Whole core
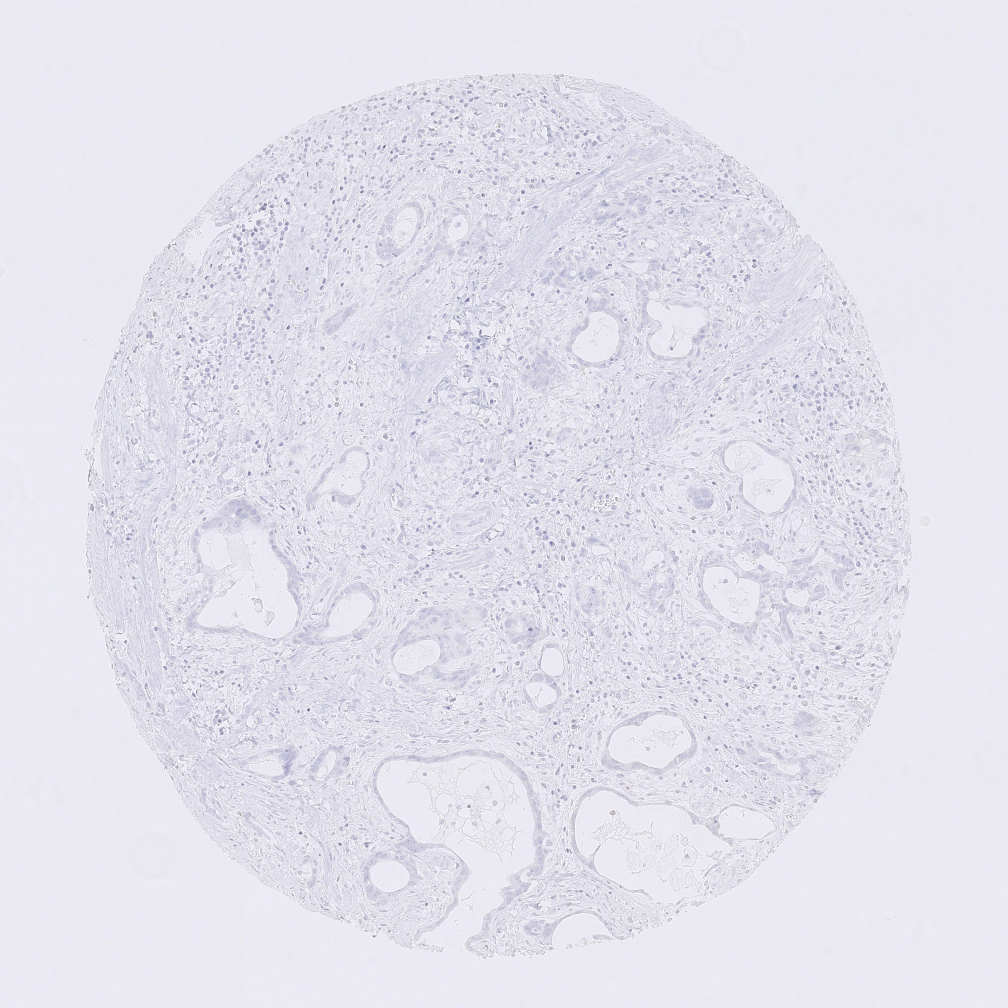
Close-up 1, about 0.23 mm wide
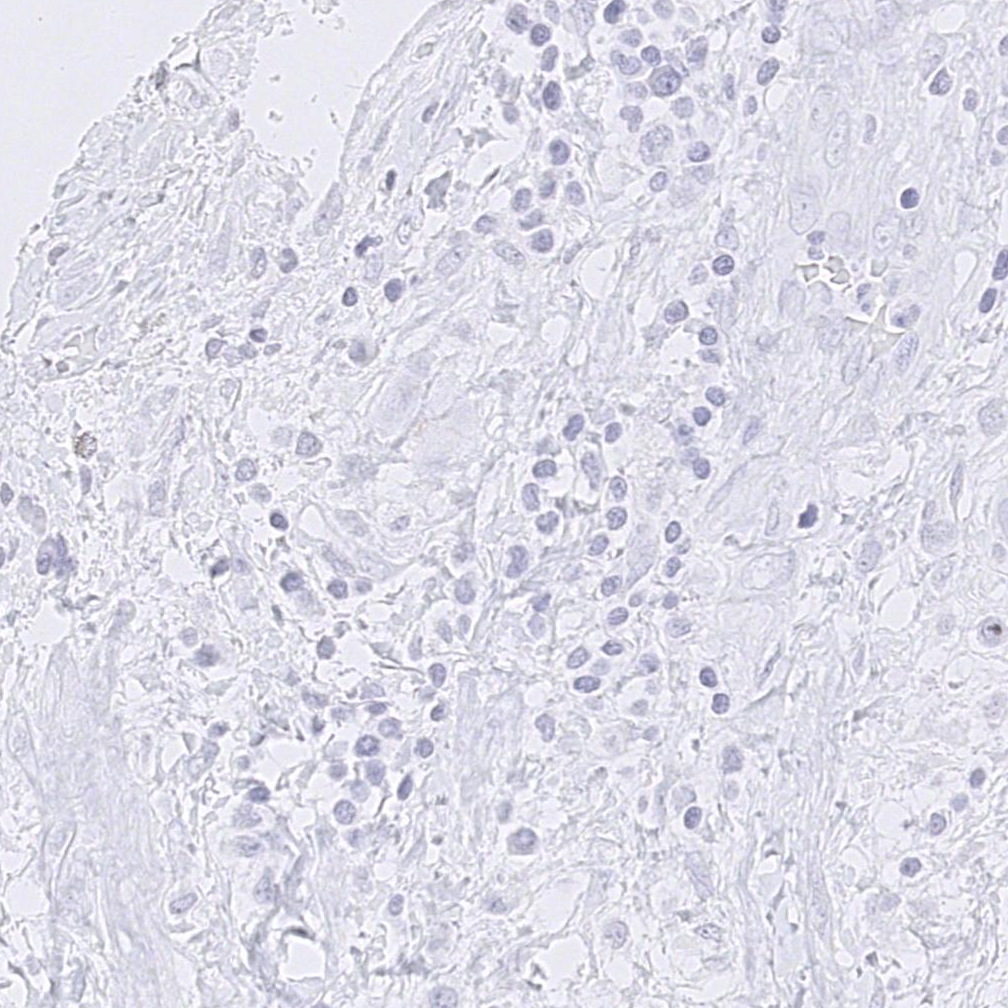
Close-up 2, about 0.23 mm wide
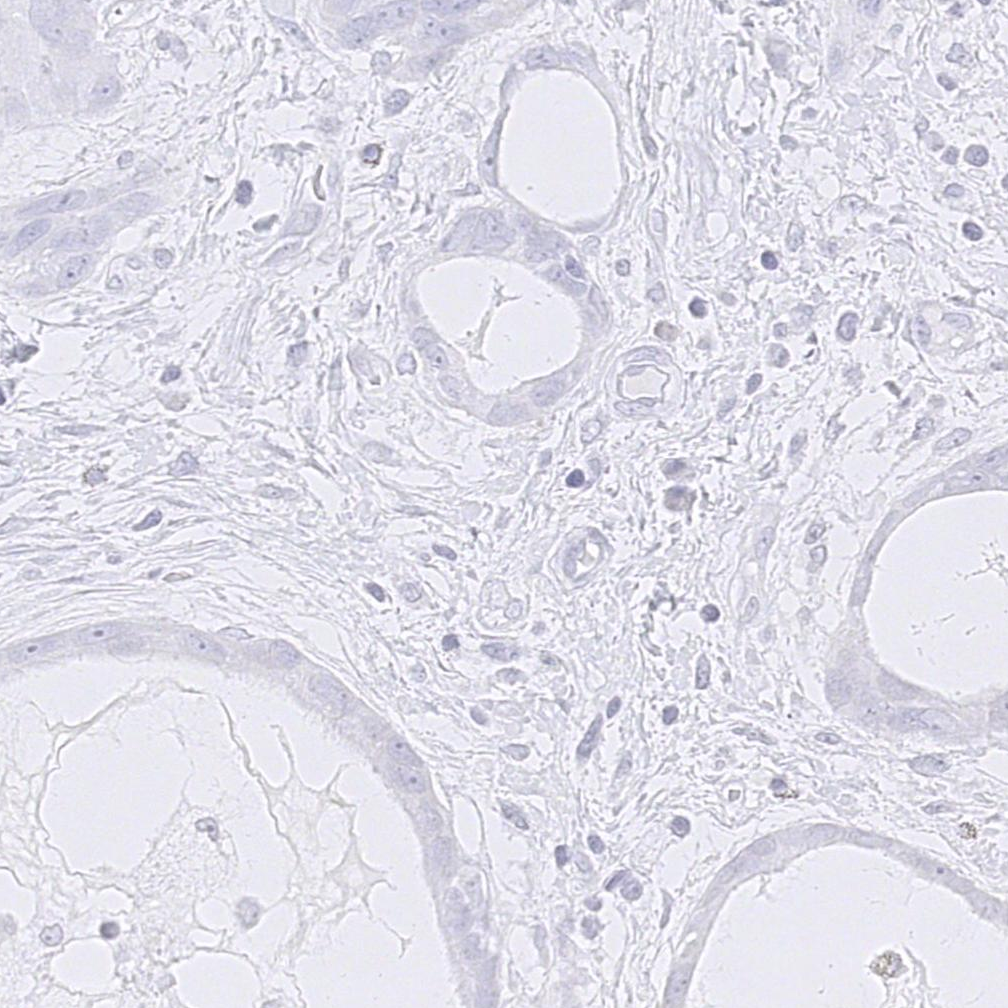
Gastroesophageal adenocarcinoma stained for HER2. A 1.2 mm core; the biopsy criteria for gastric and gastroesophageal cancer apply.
{"her2_score": "0", "interpretation": "negative"}